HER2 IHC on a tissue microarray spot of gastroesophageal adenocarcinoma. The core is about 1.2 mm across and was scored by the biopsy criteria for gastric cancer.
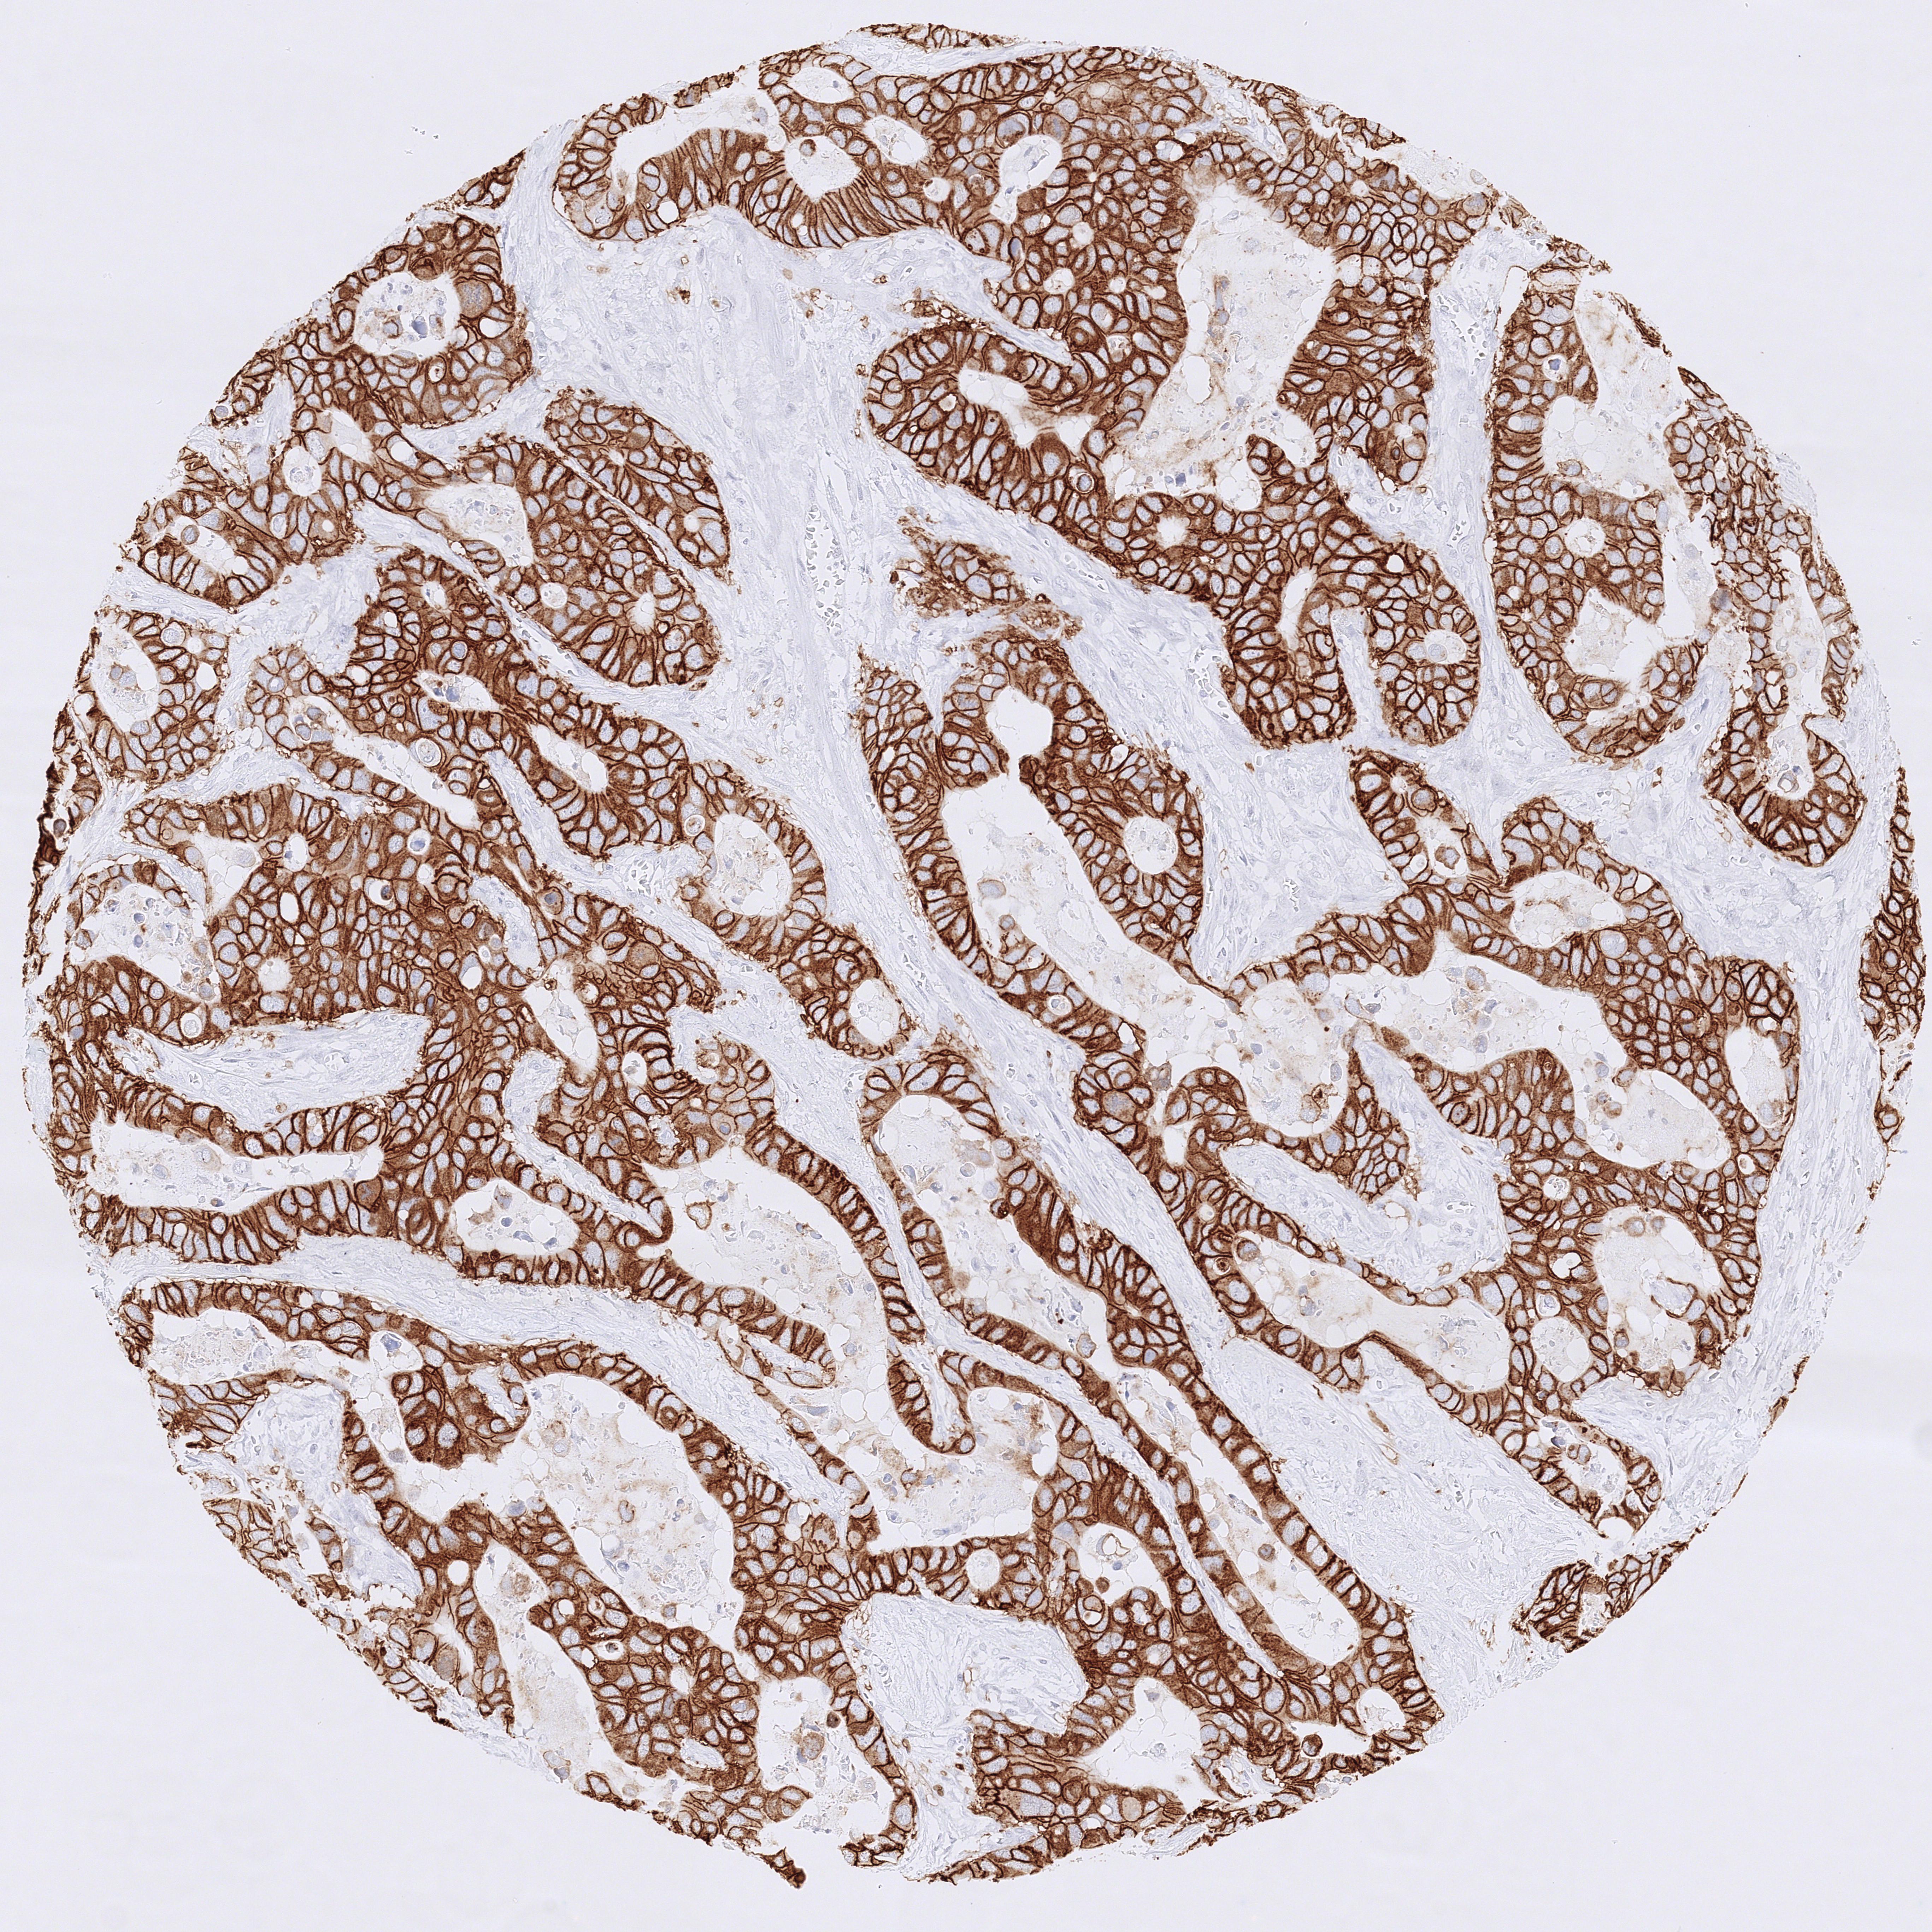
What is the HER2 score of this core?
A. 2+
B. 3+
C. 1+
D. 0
B. 3+